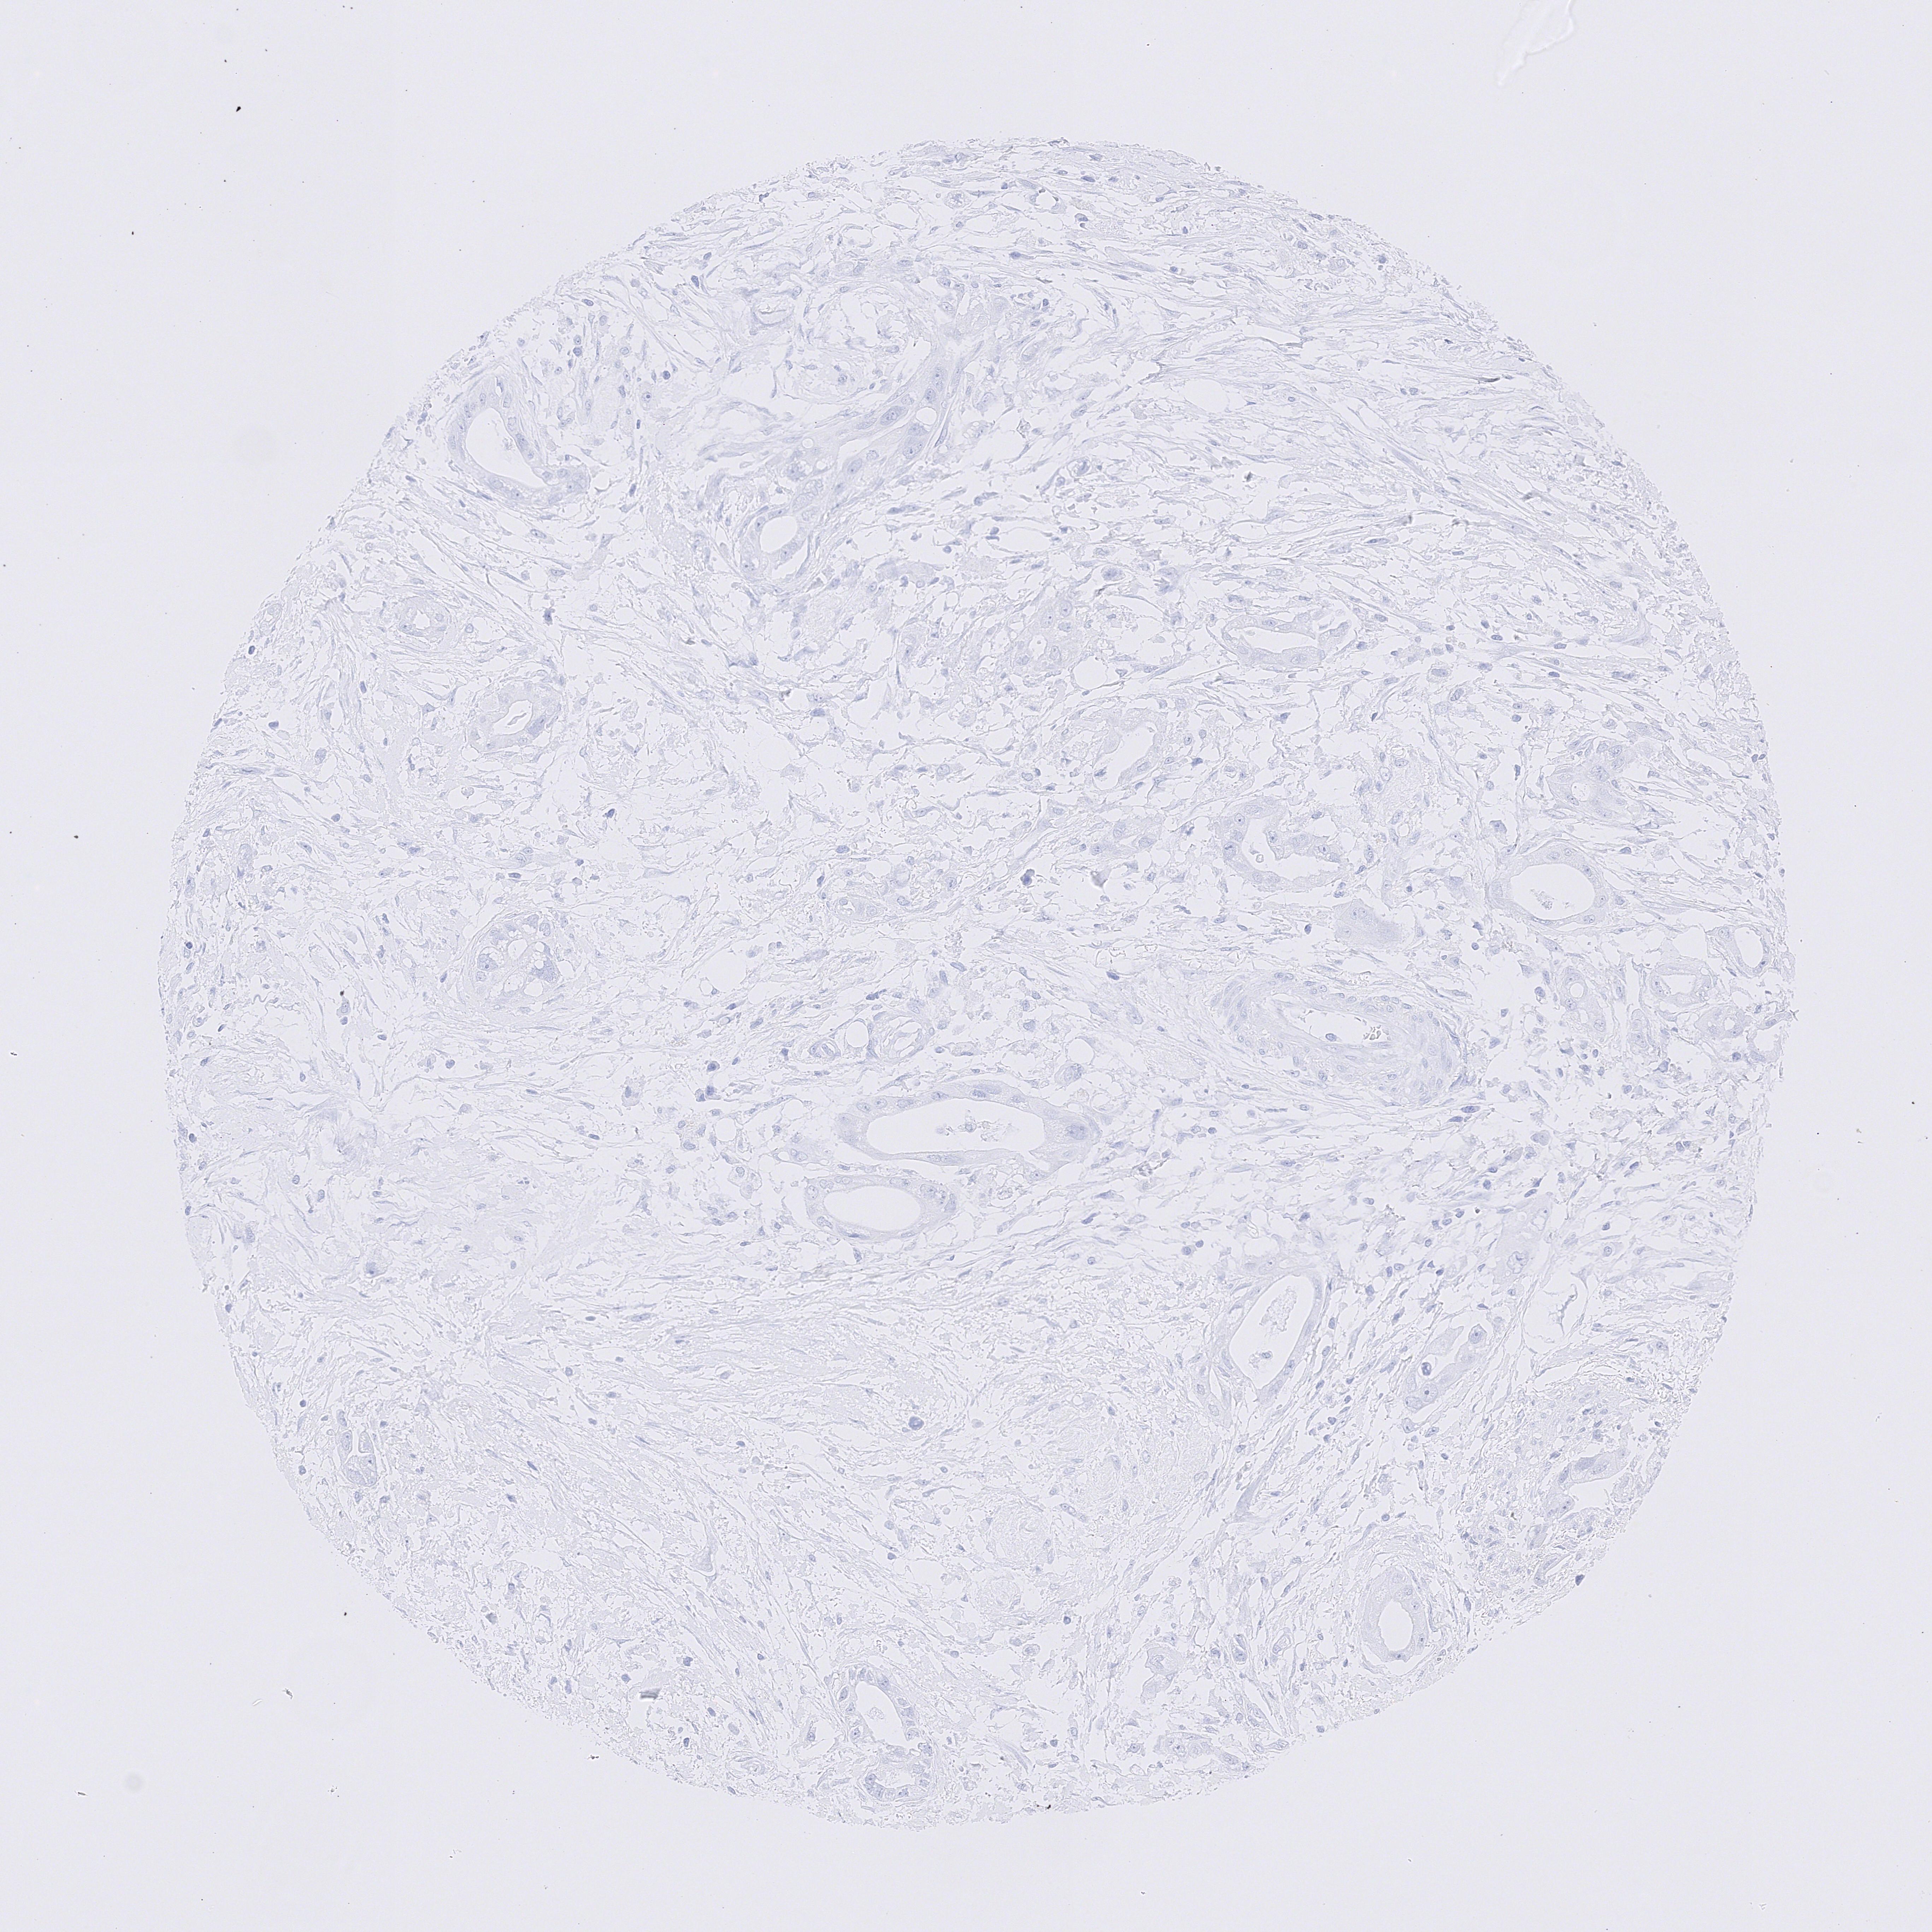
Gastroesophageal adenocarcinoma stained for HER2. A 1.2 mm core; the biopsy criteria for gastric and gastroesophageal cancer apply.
{"her2_score": "0", "interpretation": "negative"}